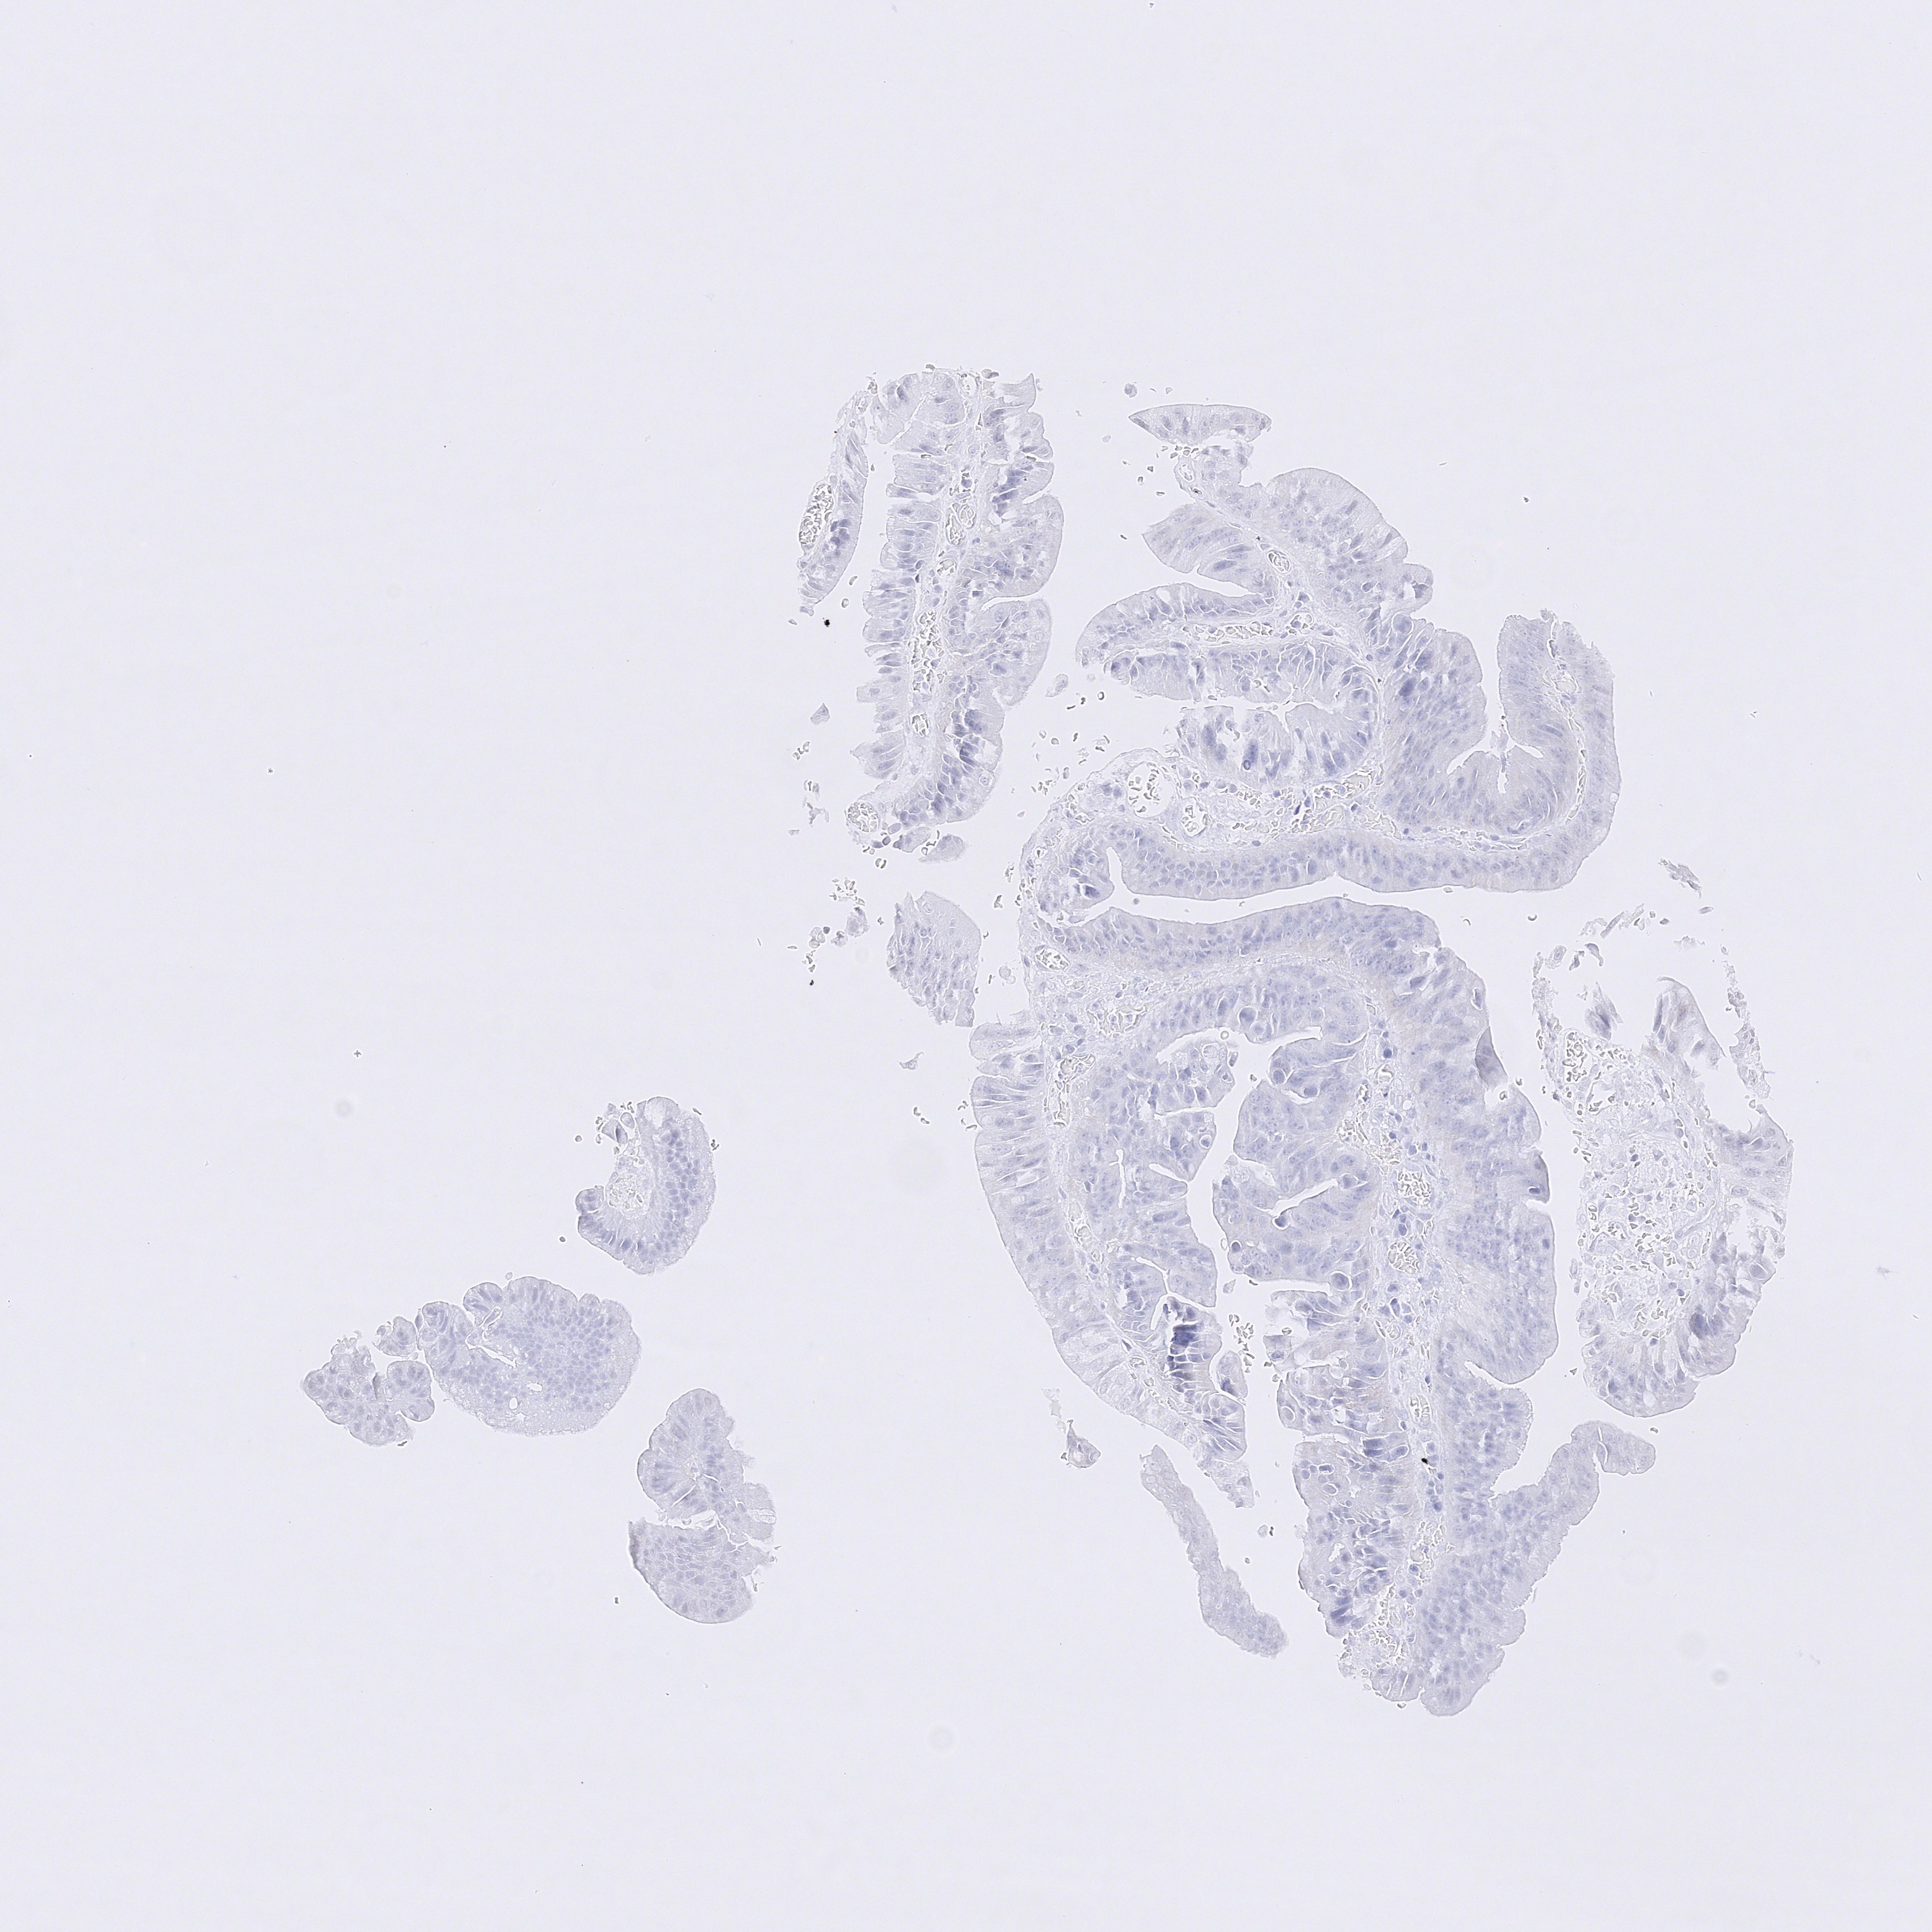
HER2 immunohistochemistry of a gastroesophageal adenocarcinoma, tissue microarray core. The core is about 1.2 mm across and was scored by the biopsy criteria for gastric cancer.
Negative for HER2 by immunohistochemistry (score 0).